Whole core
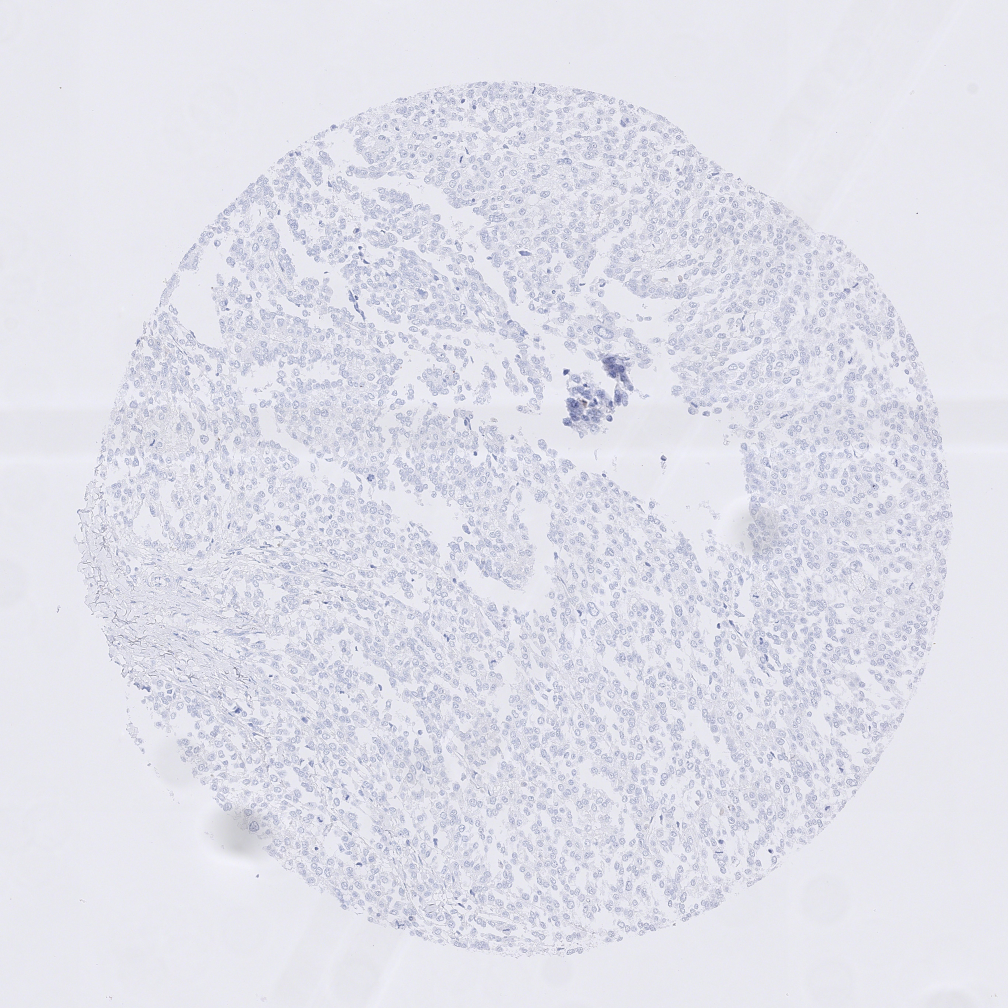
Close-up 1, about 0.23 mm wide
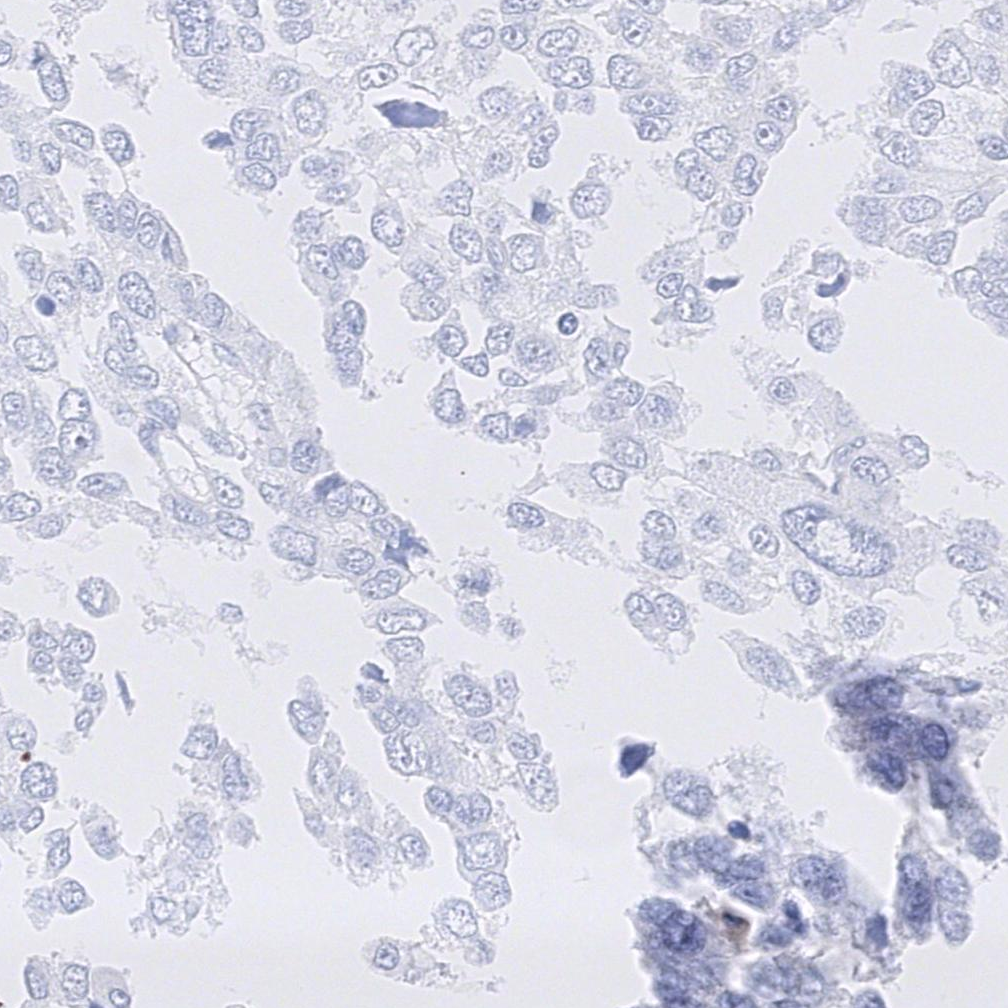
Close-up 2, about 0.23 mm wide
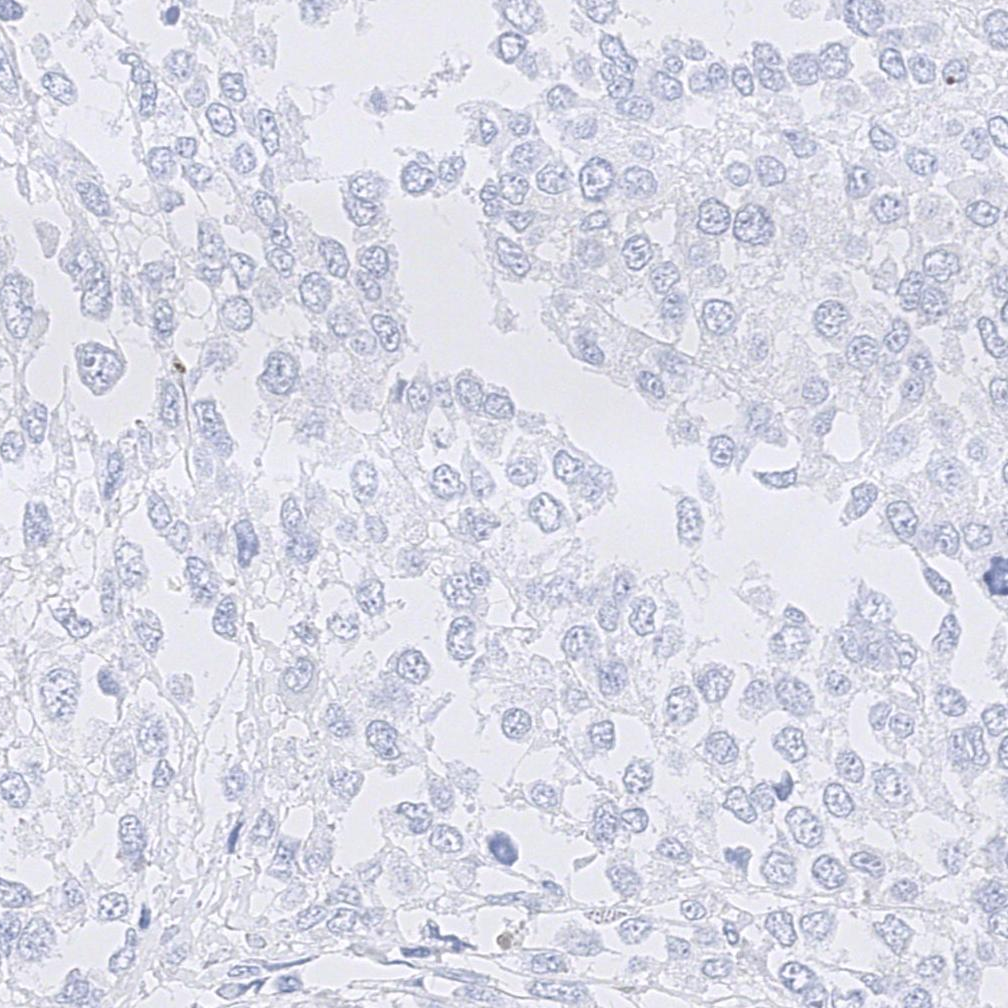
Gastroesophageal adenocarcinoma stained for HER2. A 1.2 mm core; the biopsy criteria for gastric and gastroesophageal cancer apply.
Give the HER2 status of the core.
The core is HER2-negative.